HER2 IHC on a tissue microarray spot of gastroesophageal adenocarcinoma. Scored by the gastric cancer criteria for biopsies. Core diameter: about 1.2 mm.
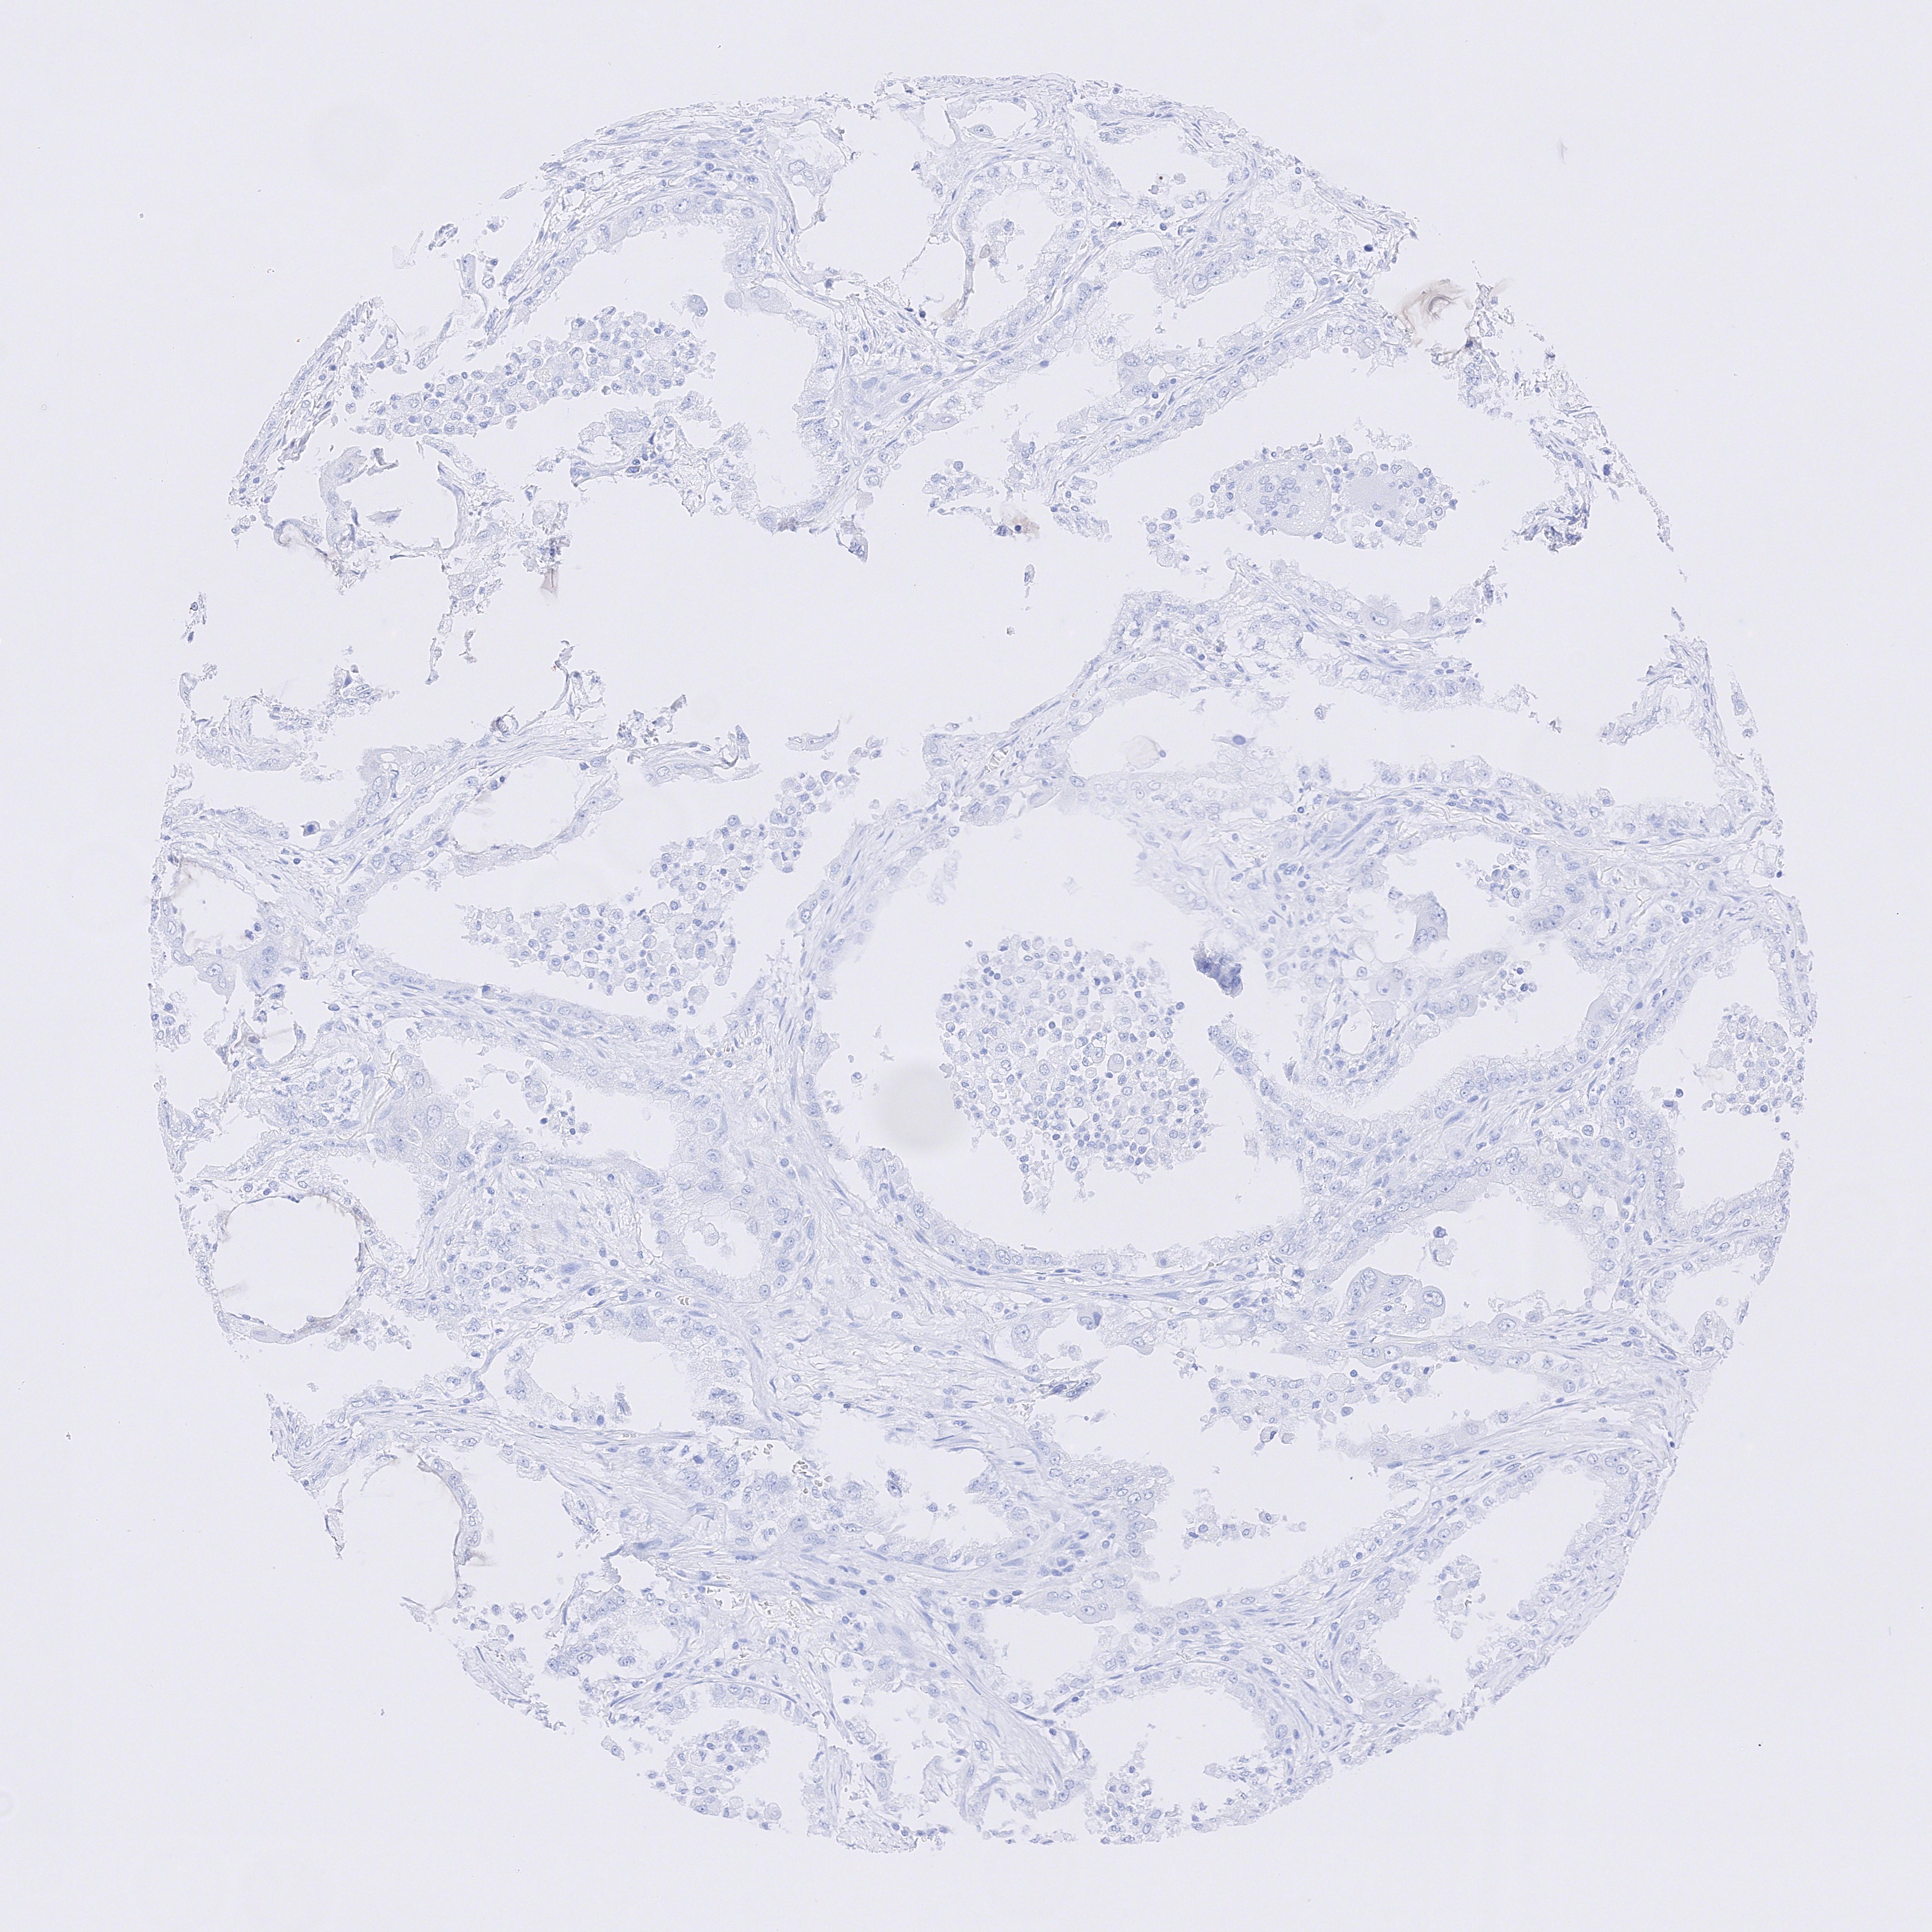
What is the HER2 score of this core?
Score 0, which is negative.